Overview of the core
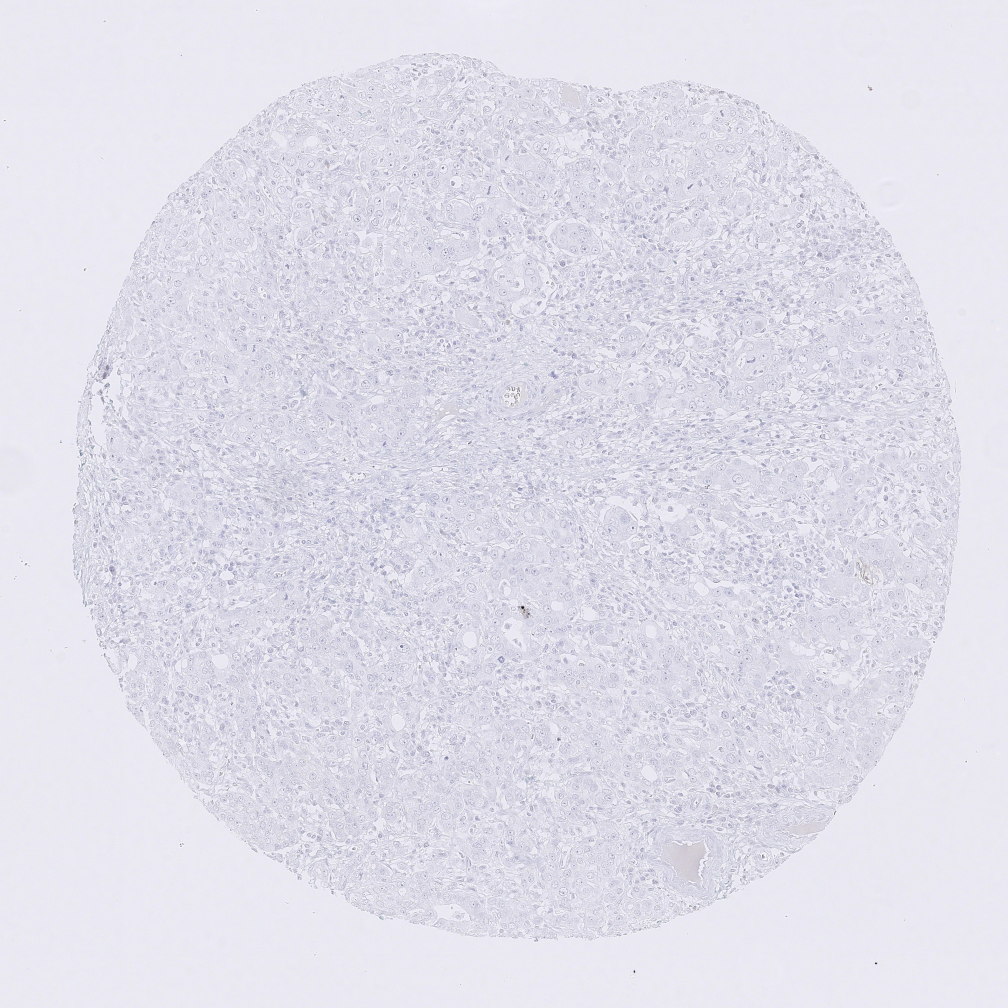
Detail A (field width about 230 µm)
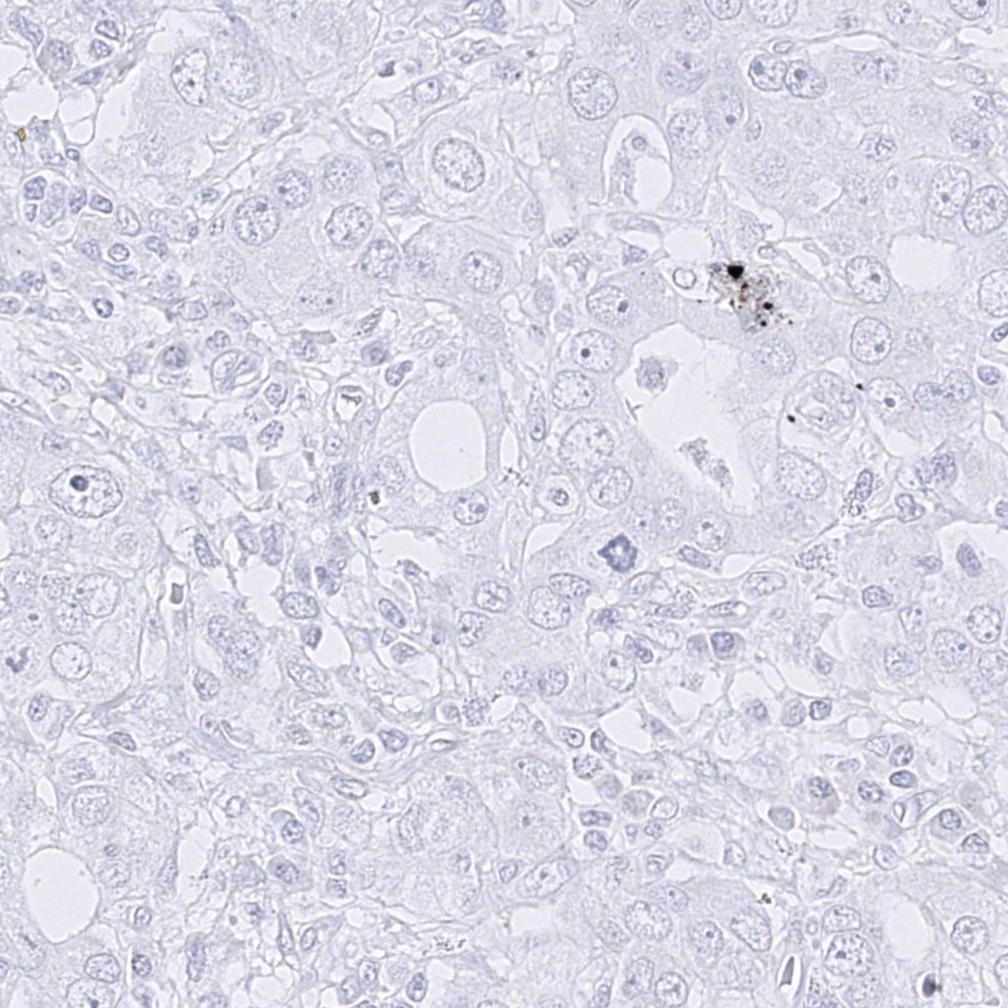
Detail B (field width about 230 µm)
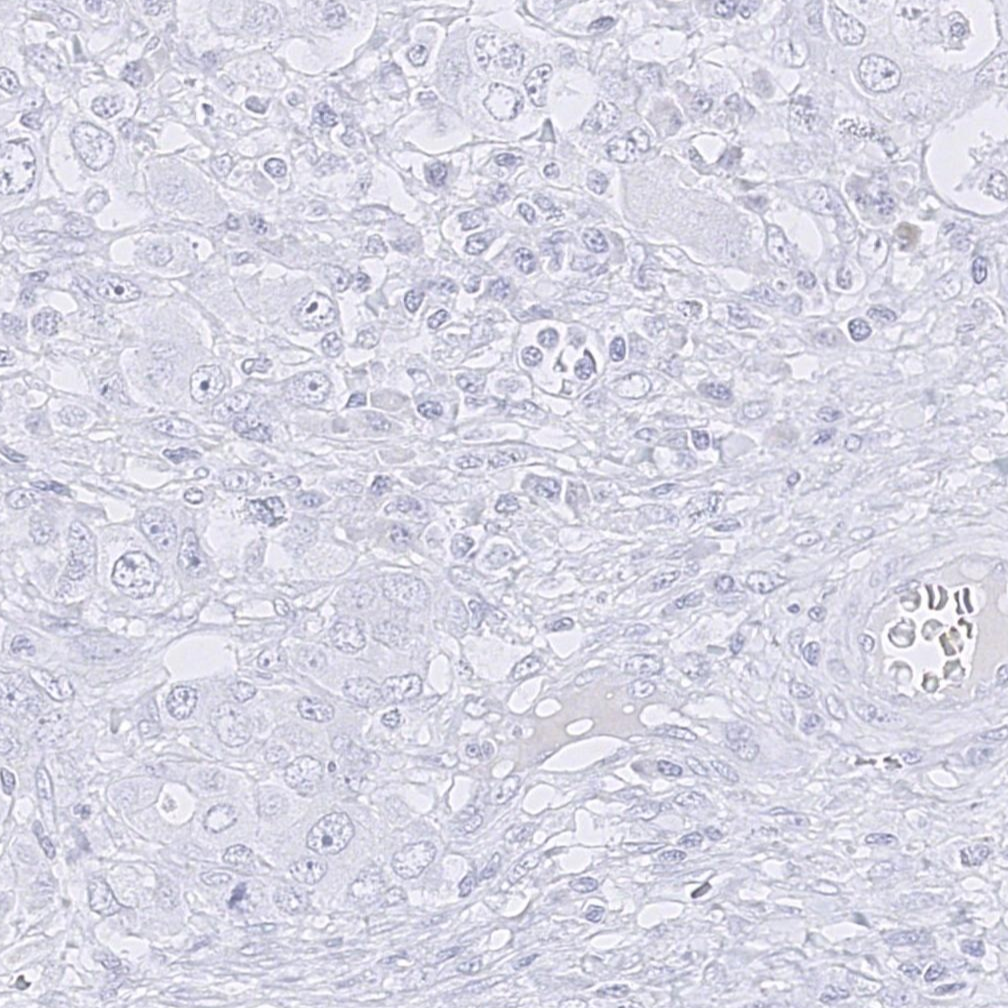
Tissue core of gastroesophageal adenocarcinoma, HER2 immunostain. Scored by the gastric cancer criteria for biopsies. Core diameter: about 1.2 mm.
HER2 IHC score: 0
Interpretation: negative